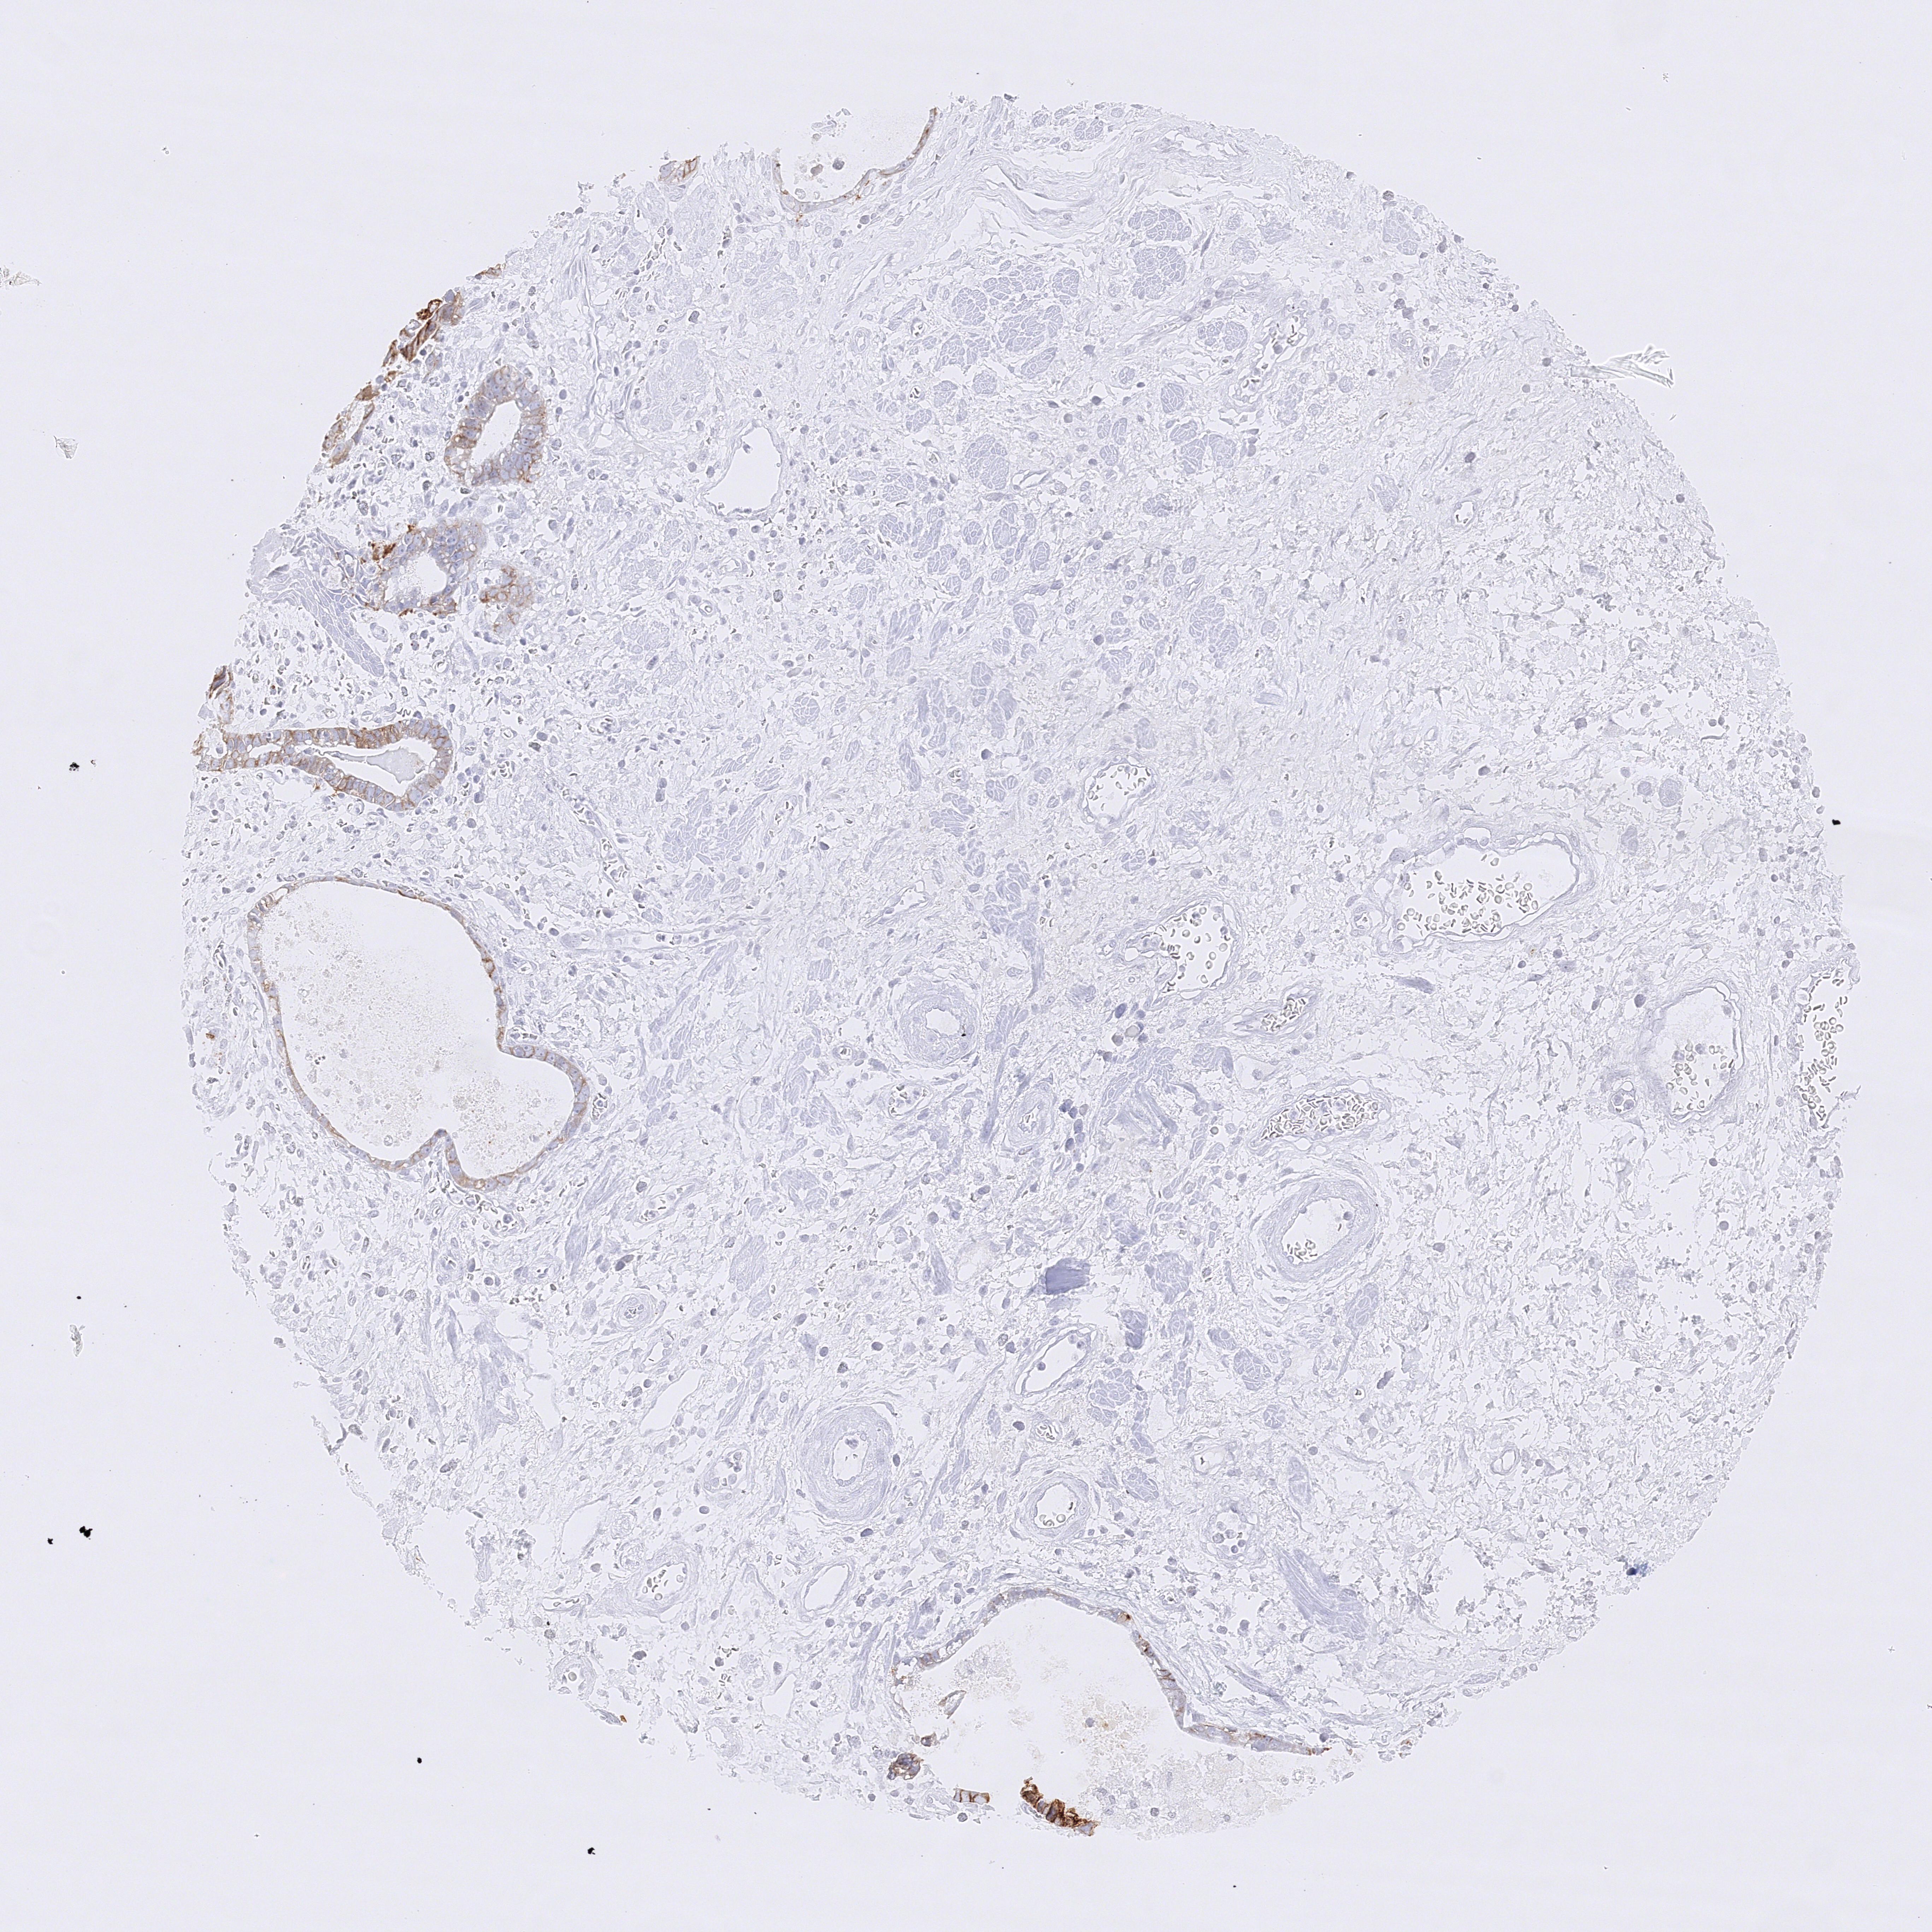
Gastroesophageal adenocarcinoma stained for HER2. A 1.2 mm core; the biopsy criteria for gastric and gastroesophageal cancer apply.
IHC score: 1+
Interpretation: negative